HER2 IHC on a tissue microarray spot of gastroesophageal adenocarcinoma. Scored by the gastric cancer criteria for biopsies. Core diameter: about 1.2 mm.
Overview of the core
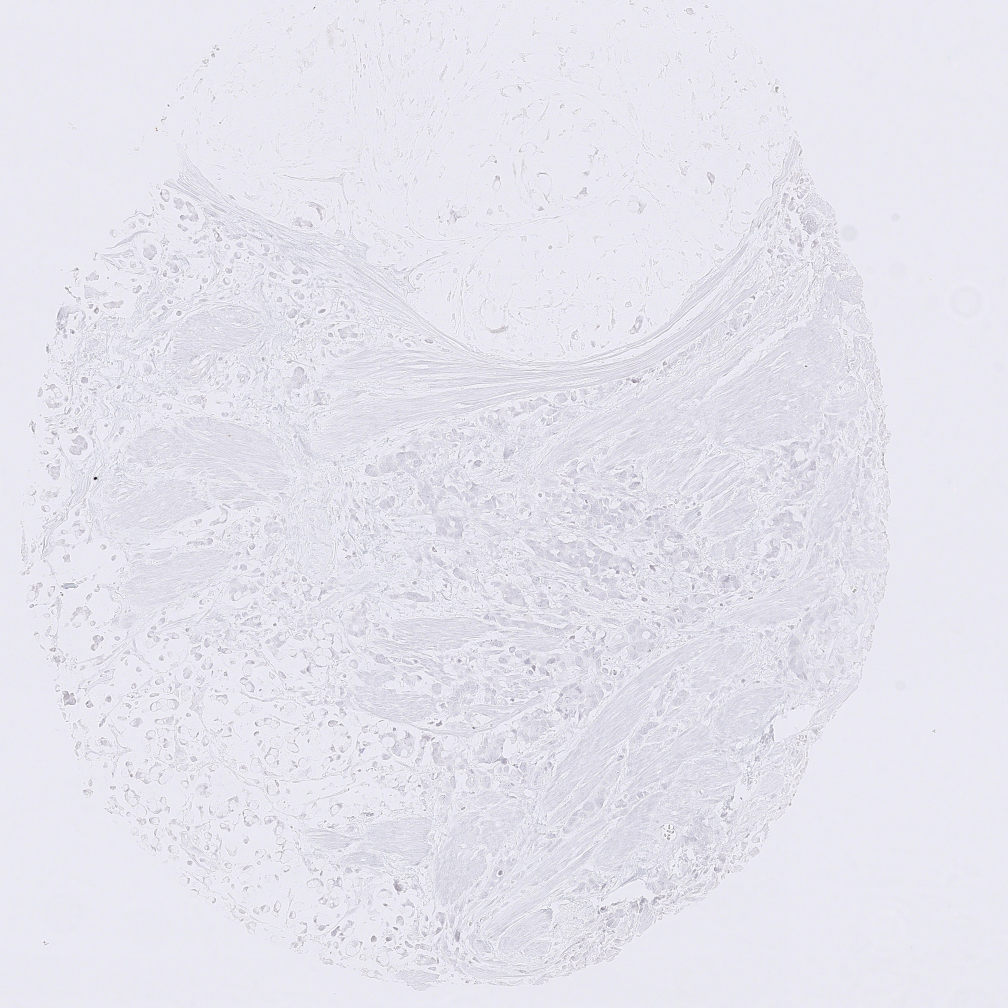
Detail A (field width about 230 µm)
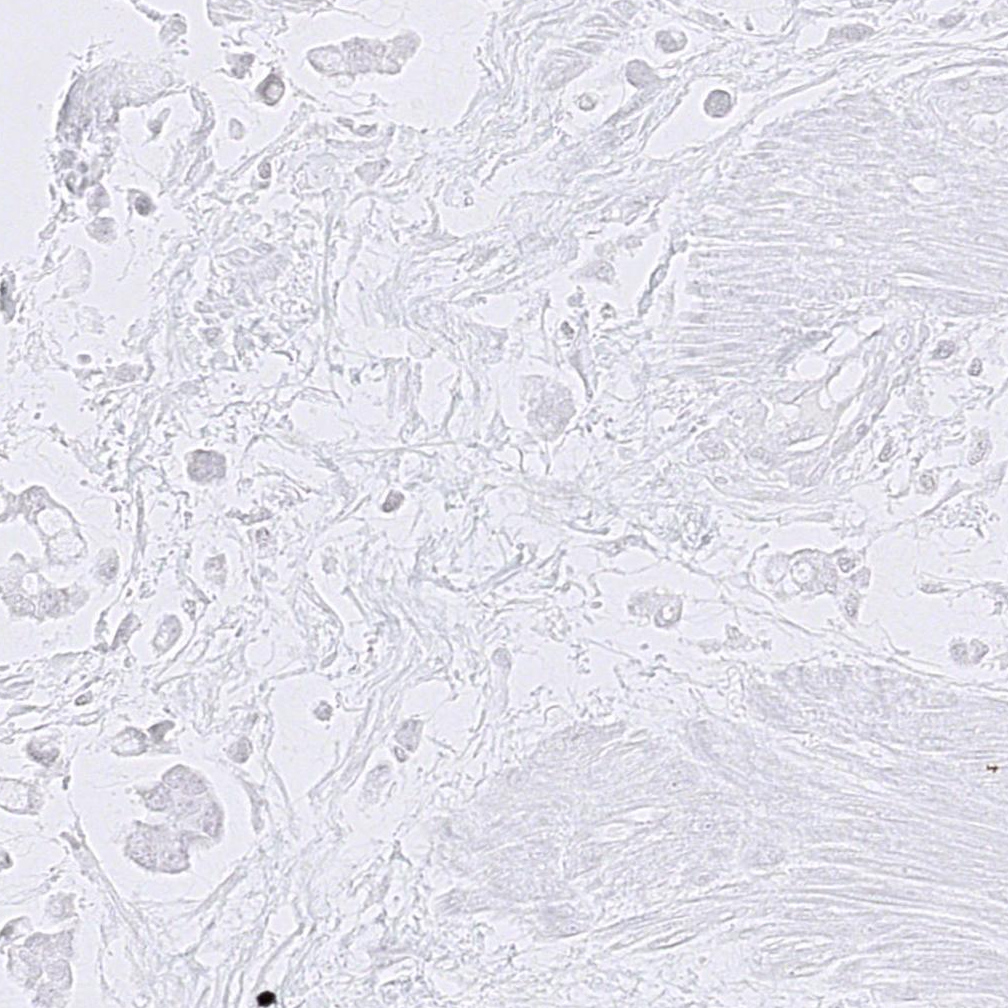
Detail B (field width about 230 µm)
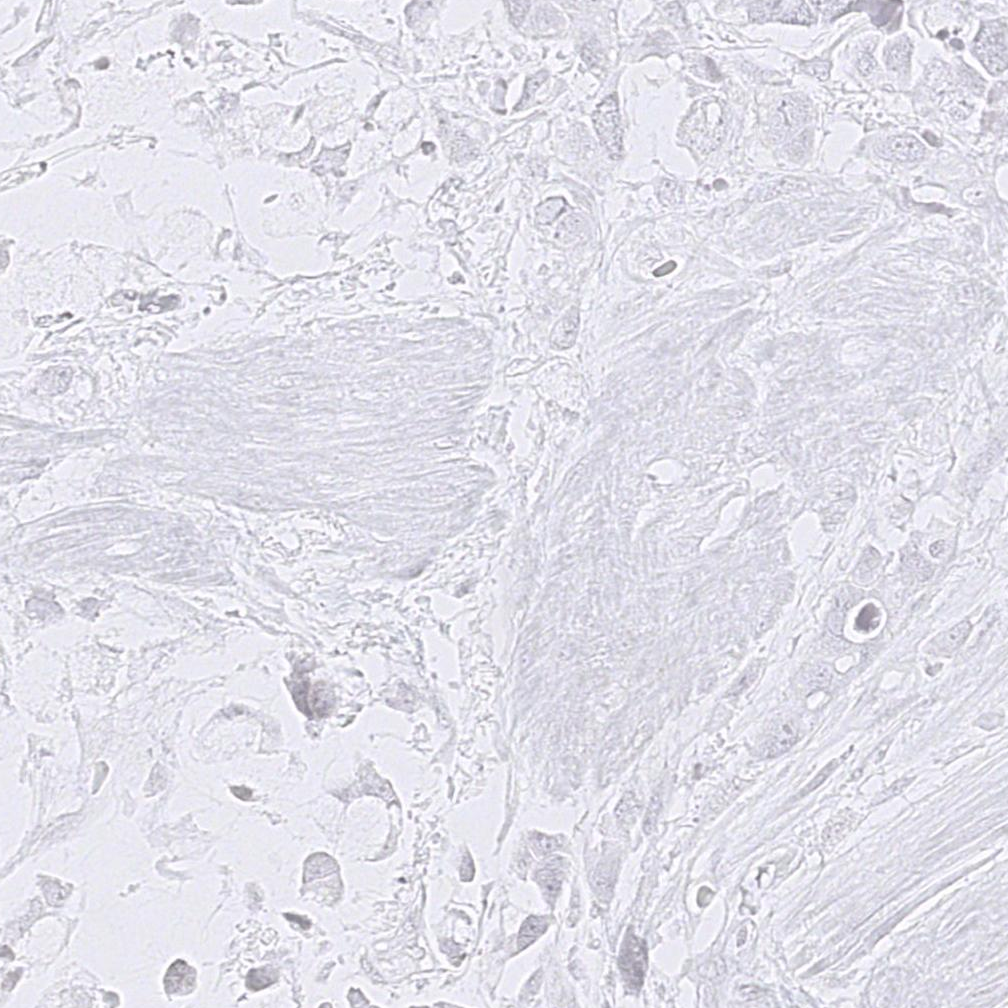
HER2 IHC score 0, negative.